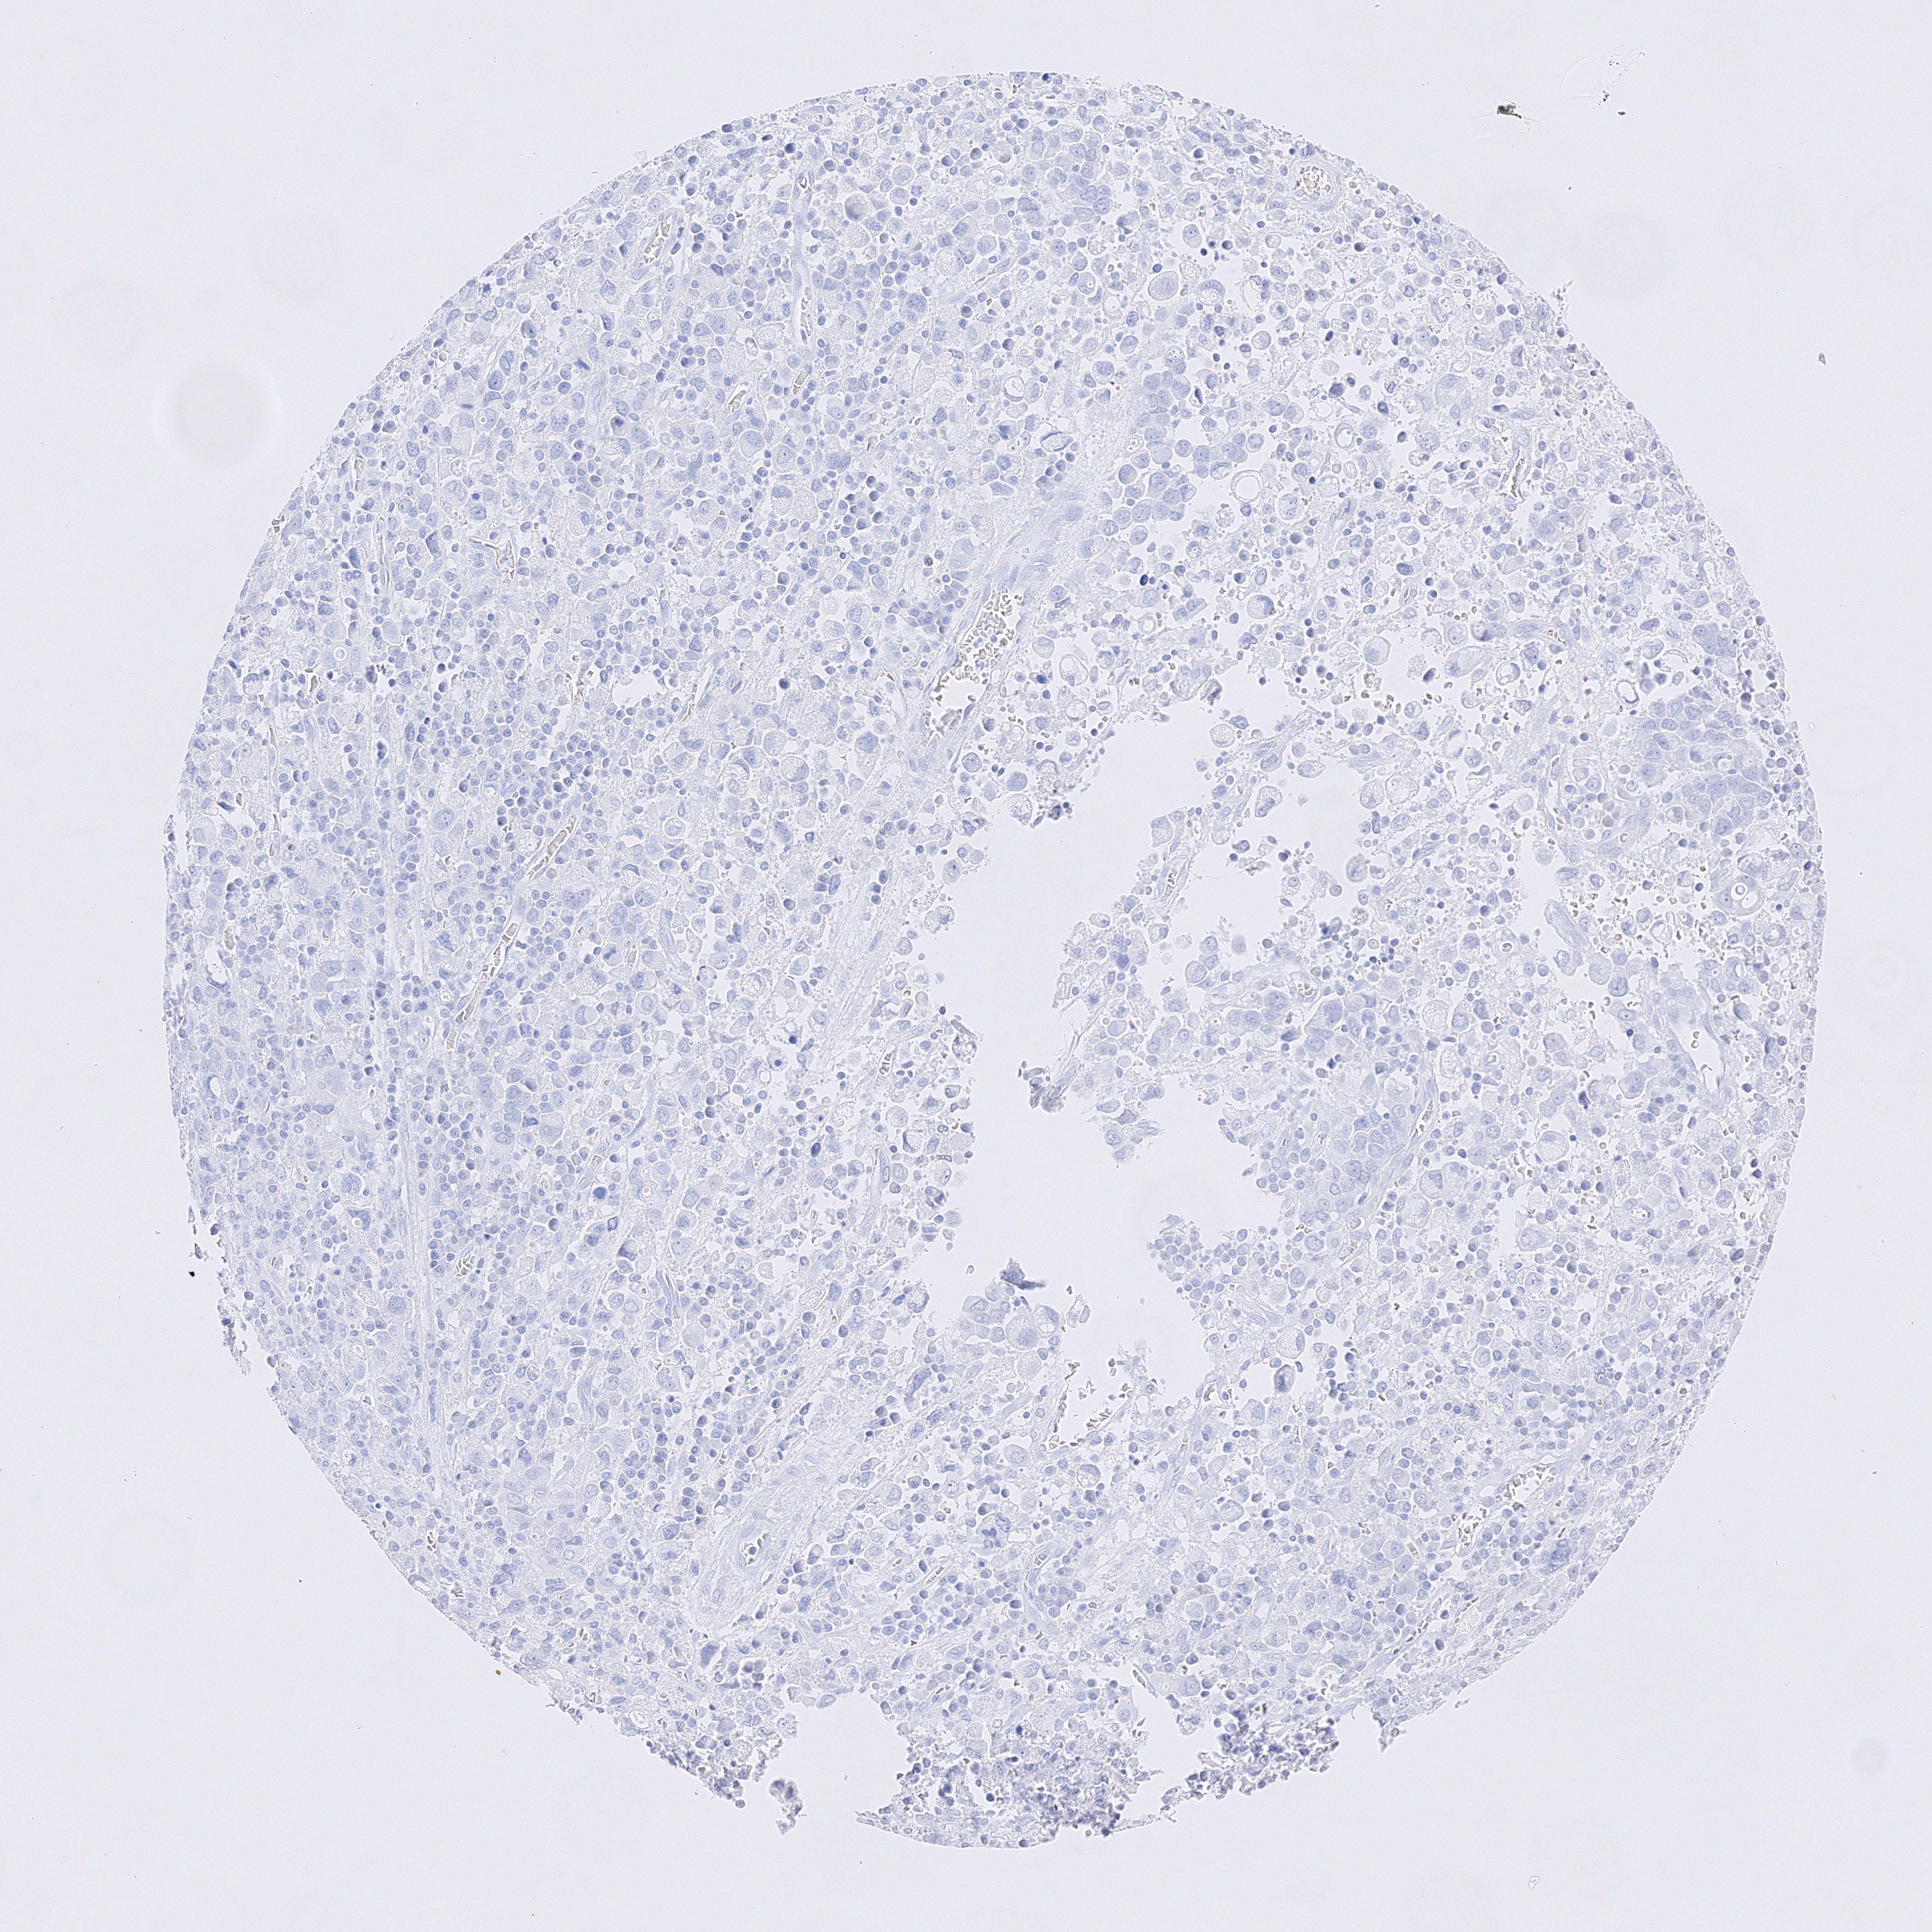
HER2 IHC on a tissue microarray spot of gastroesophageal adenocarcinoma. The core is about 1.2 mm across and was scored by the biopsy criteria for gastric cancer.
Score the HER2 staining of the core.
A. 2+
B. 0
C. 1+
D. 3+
B. 0